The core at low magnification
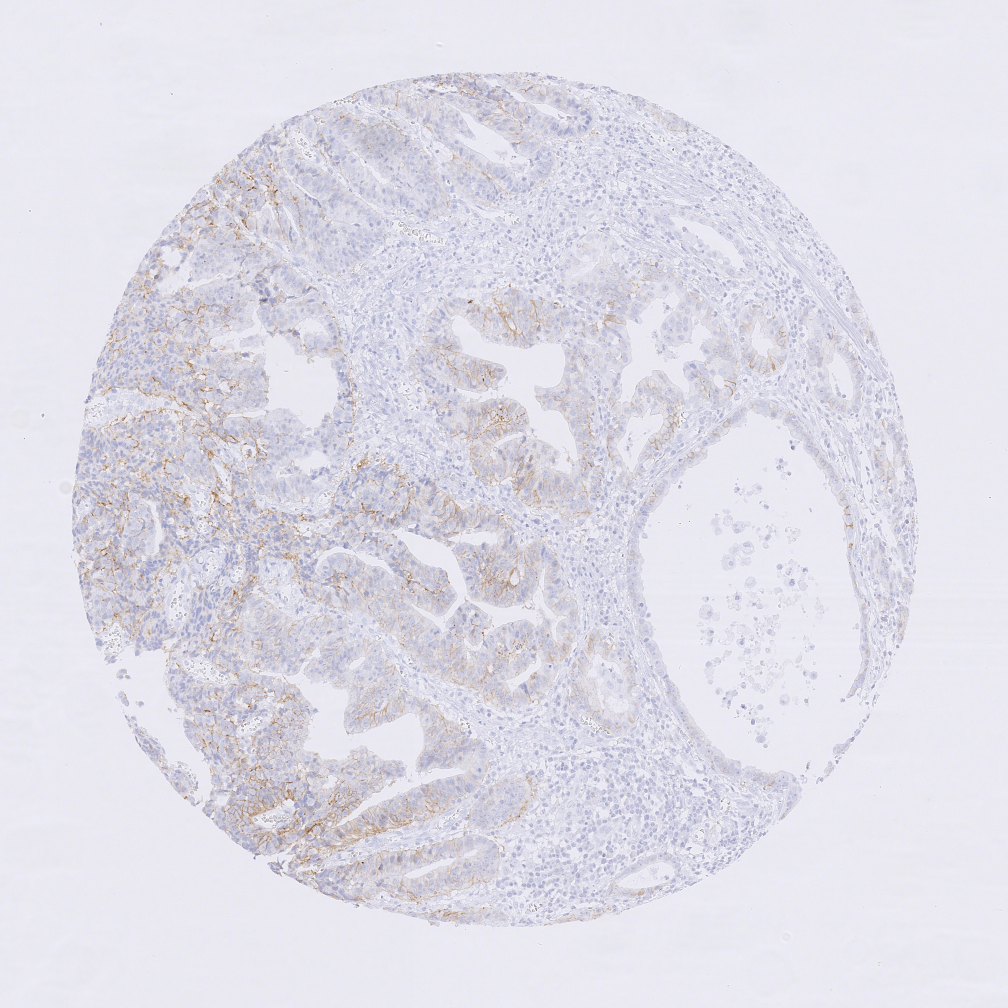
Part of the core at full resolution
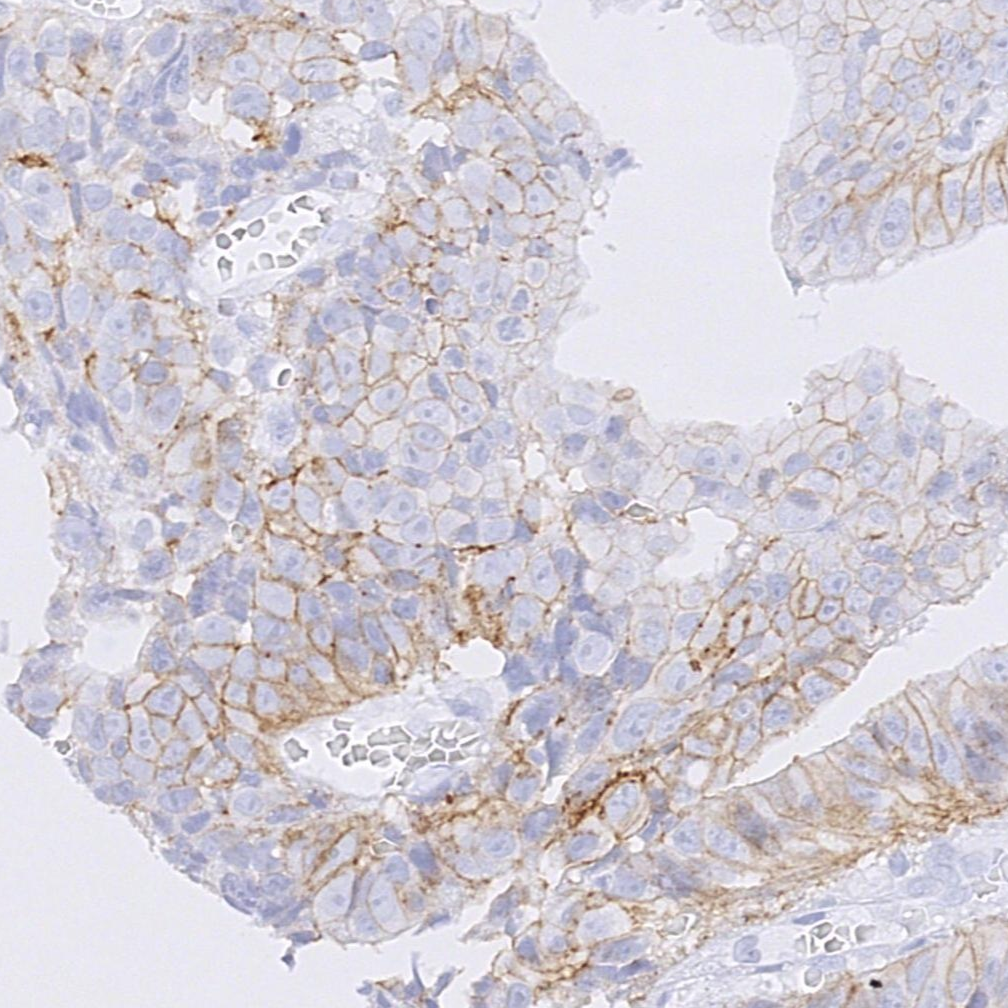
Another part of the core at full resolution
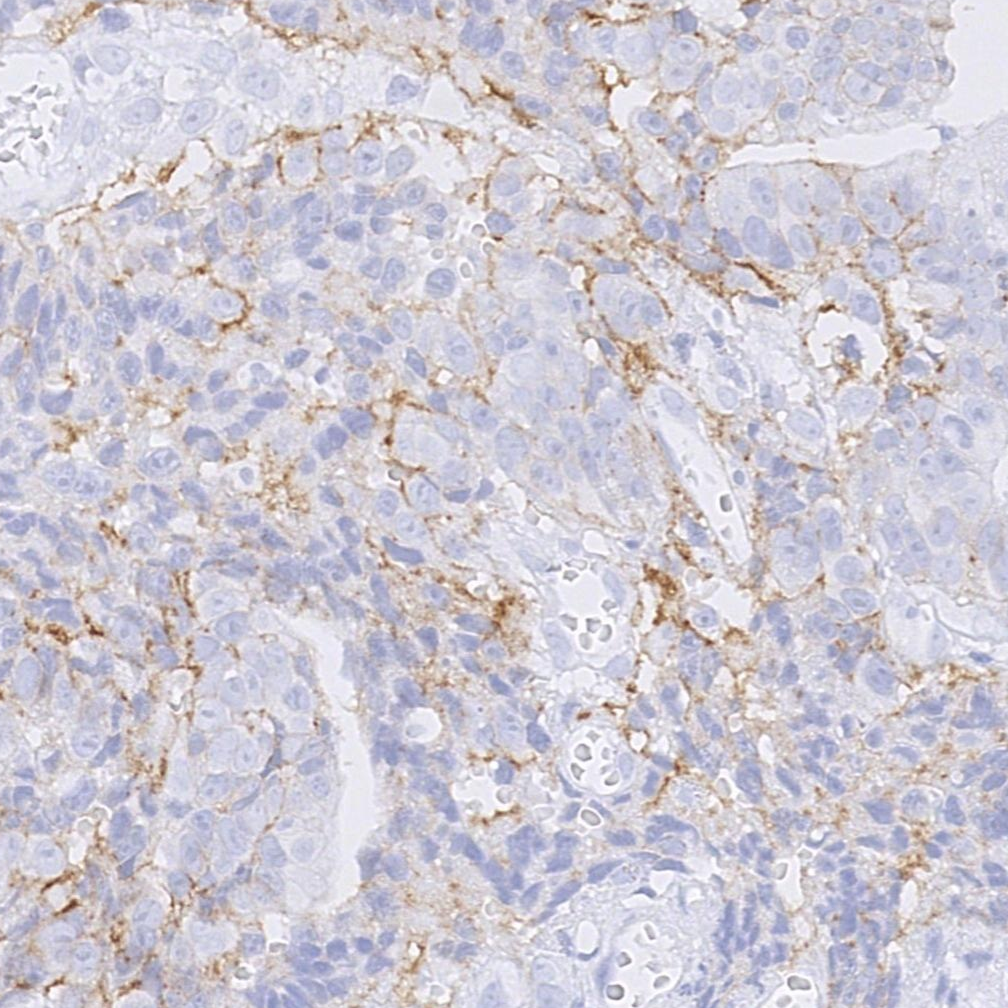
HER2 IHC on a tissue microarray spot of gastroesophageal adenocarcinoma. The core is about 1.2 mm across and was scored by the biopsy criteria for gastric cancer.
IHC score: 1+
Interpretation: negative